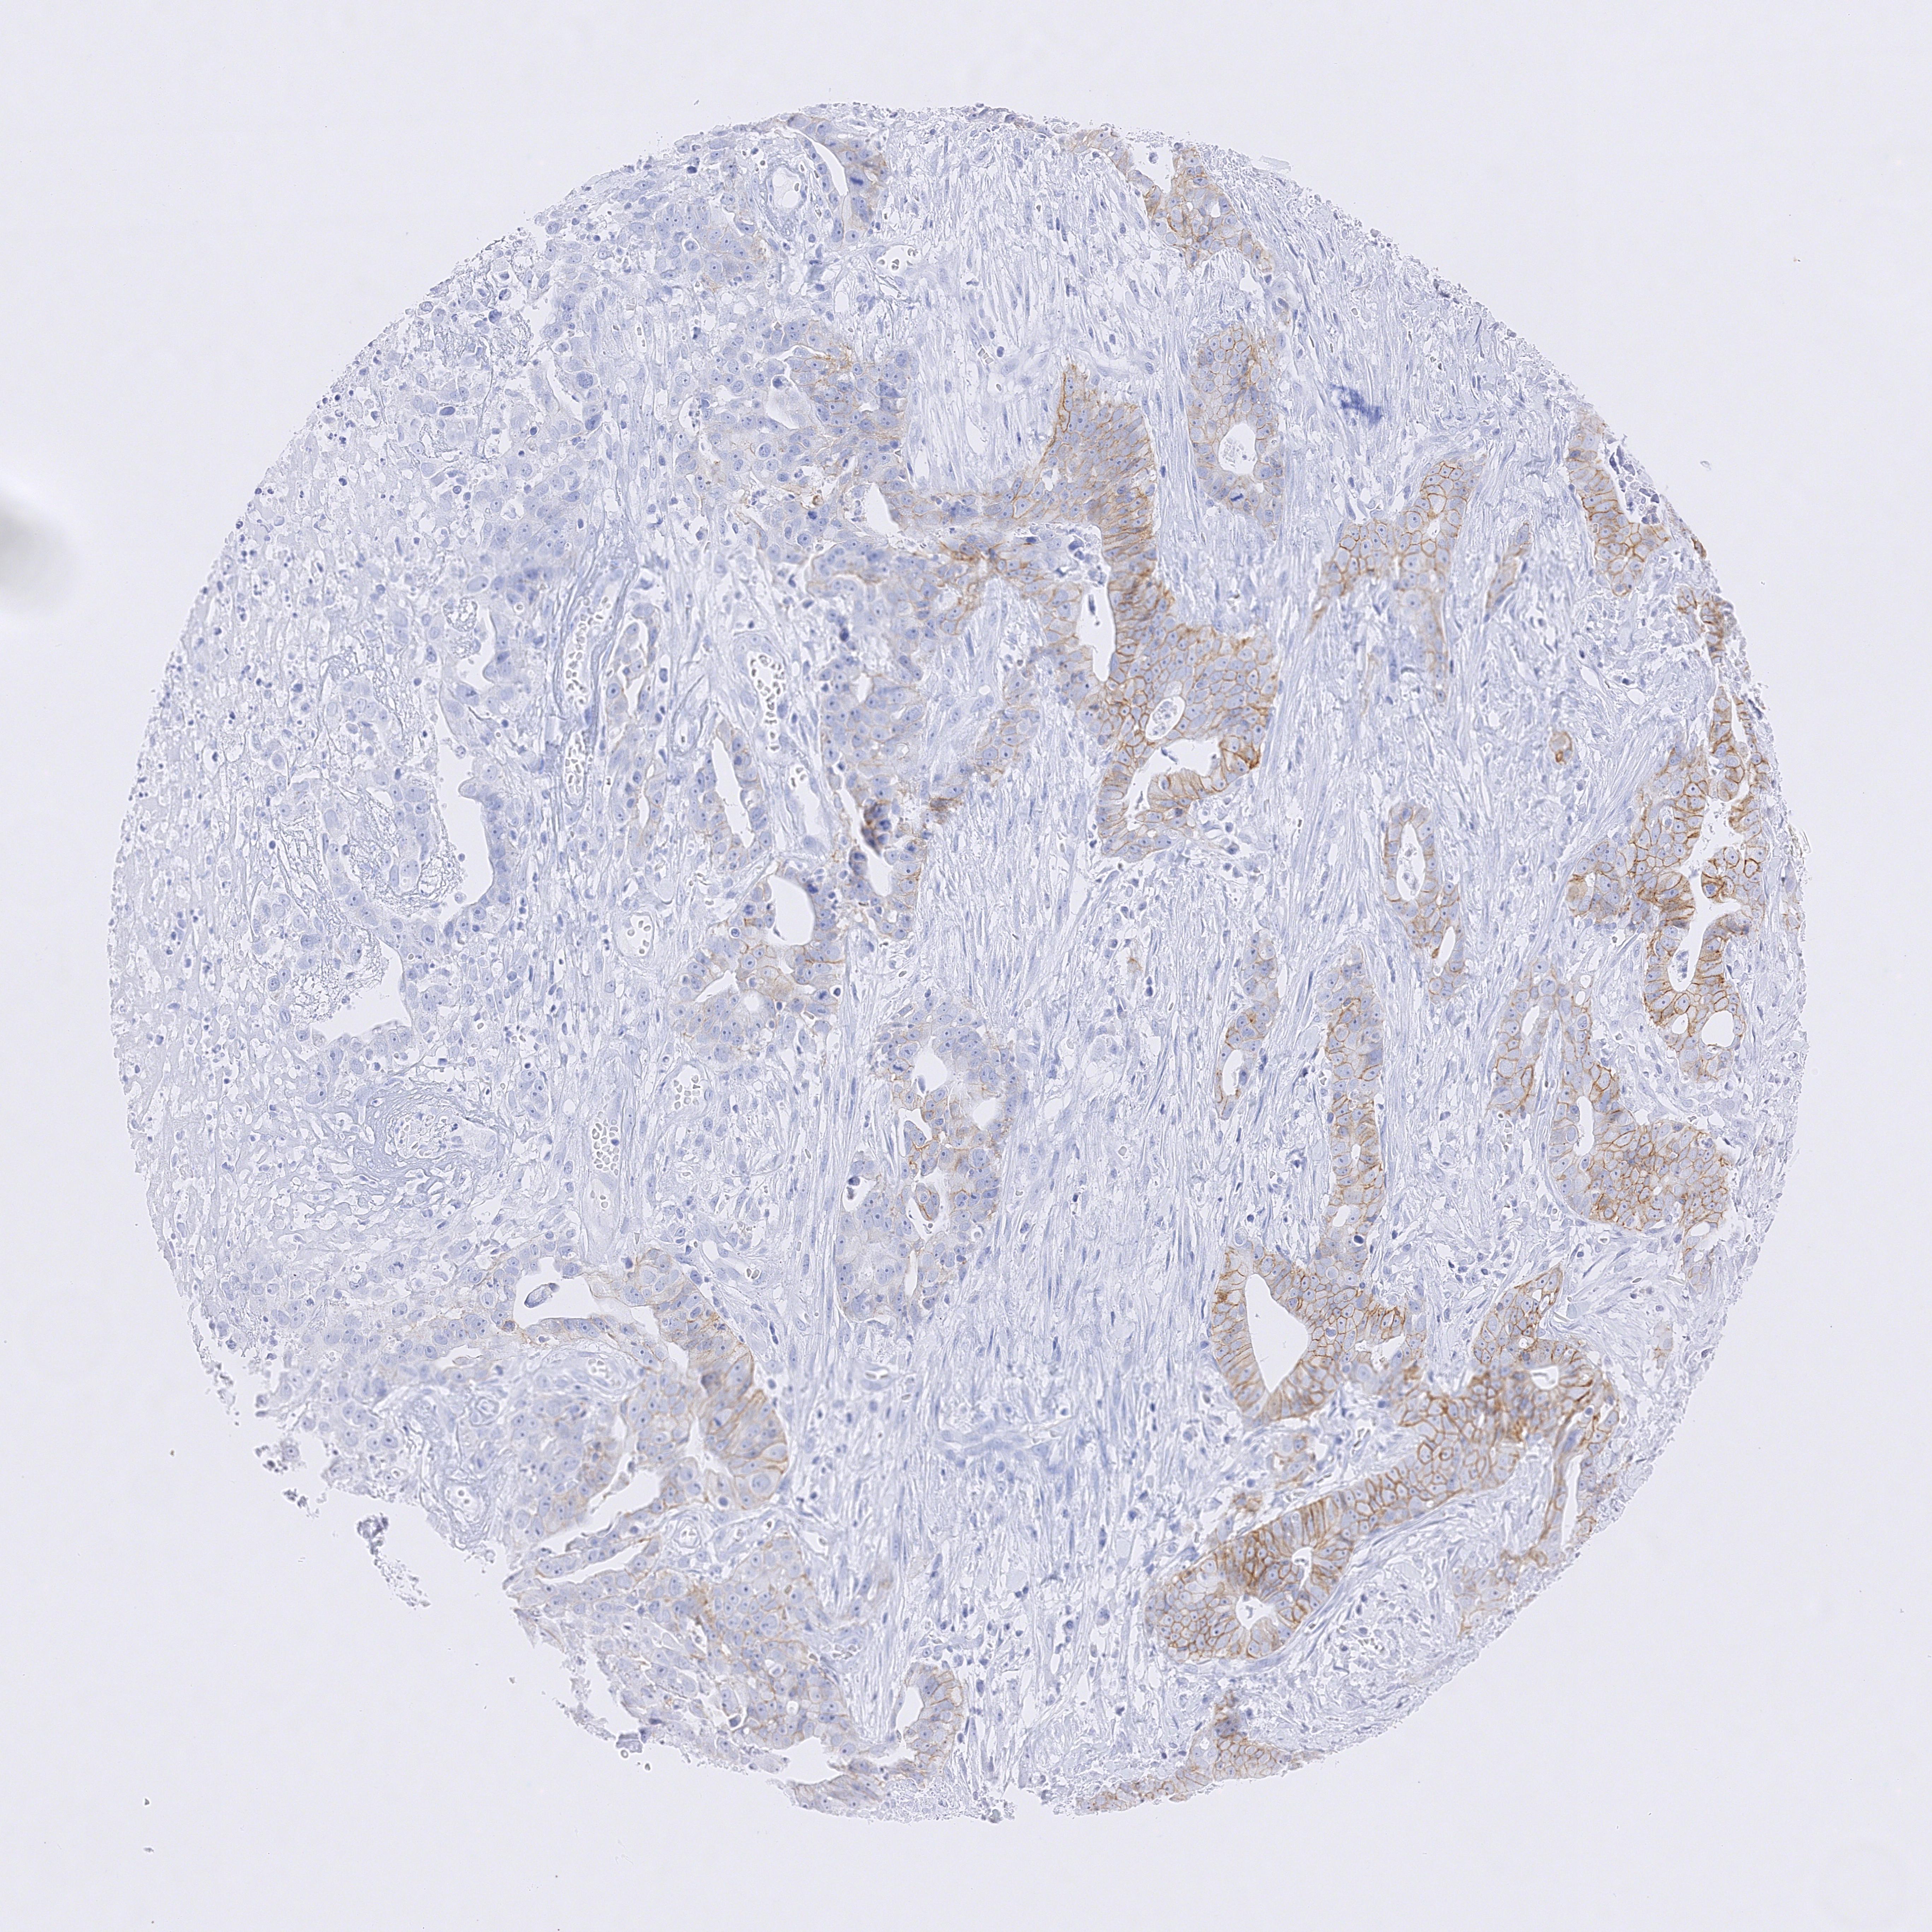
HER2 IHC on a tissue microarray spot of gastroesophageal adenocarcinoma.
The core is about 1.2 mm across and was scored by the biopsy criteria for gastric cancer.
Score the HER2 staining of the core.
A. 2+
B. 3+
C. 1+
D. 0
A. 2+
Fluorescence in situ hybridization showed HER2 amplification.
Final HER2 status: positive.